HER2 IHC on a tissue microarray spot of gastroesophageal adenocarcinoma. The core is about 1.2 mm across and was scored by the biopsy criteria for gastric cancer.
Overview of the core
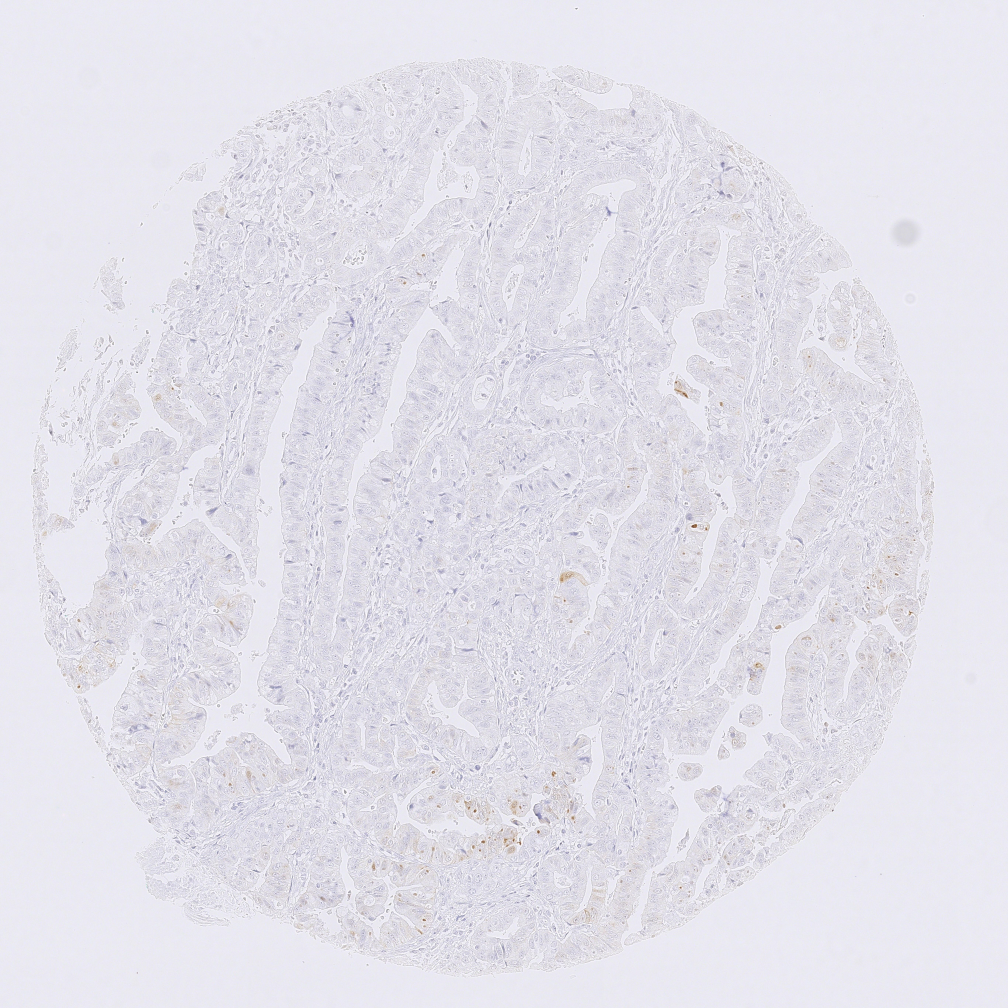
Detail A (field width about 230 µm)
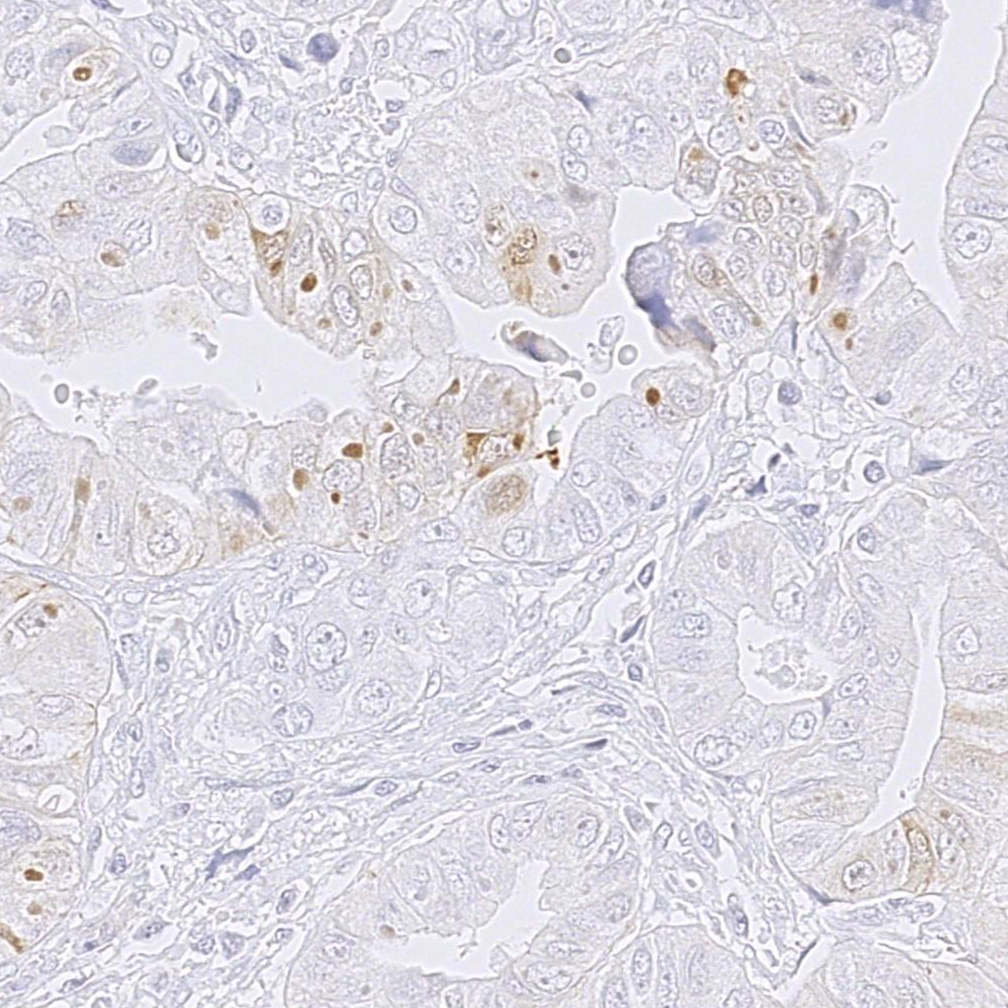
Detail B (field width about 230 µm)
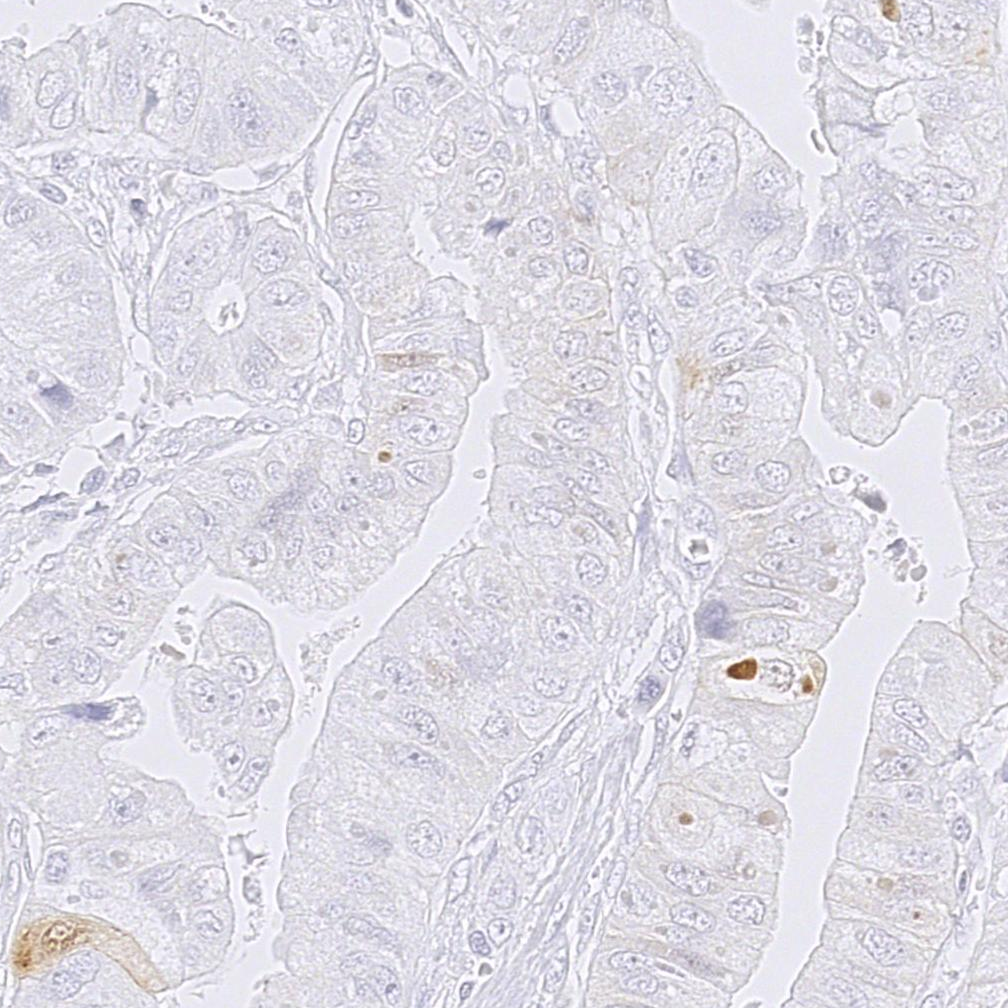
HER2 score: 0
Interpretation: negative